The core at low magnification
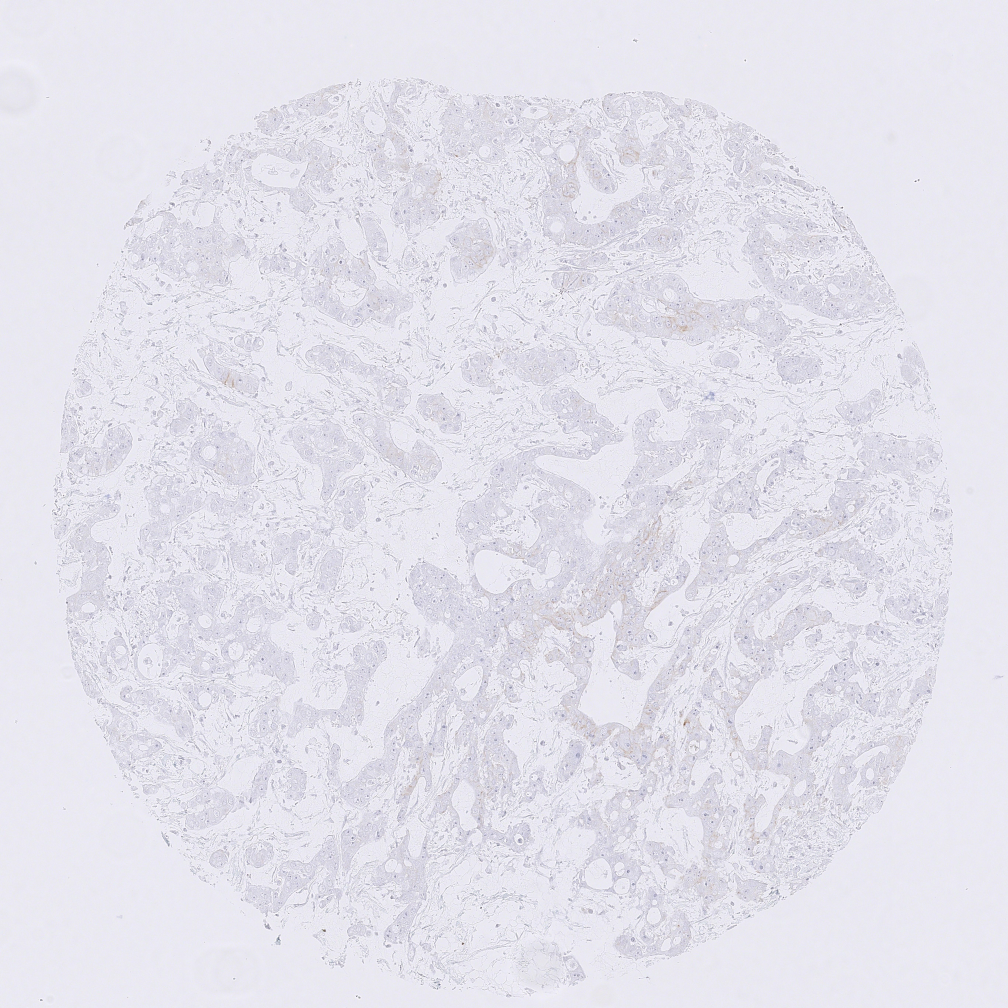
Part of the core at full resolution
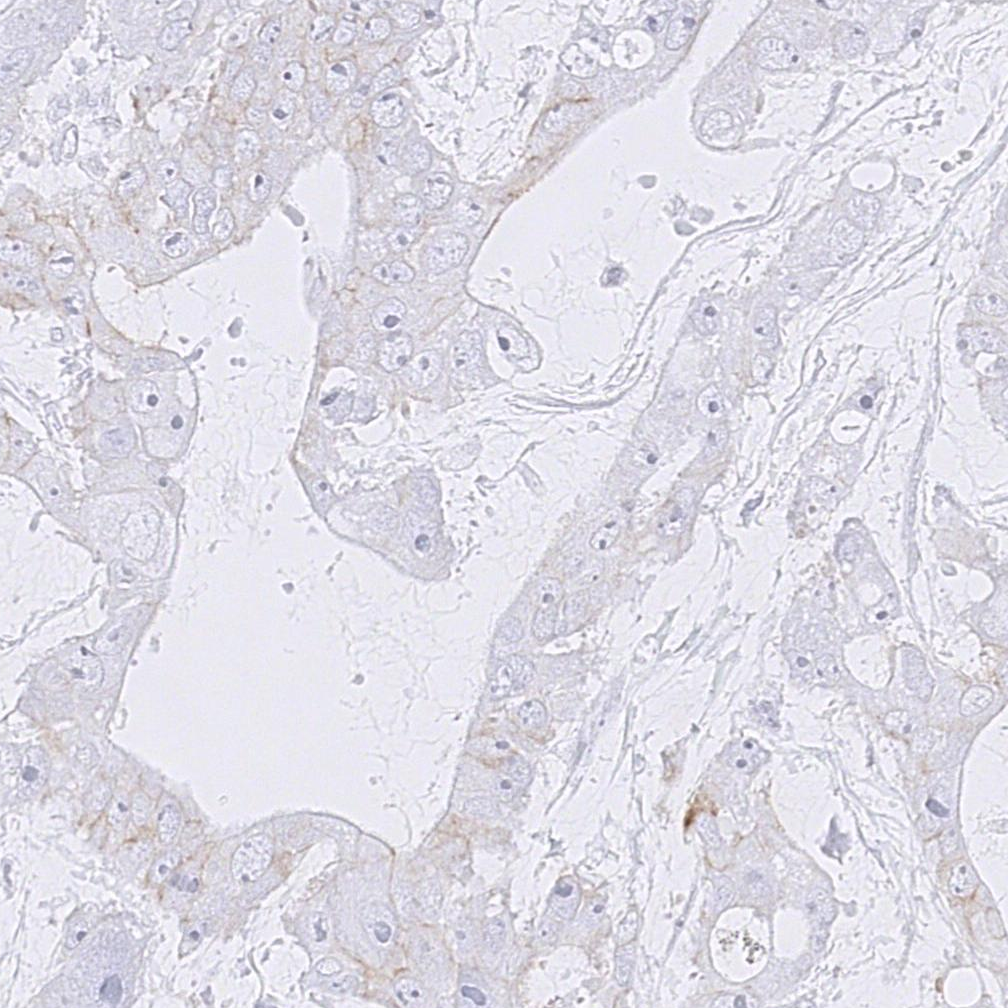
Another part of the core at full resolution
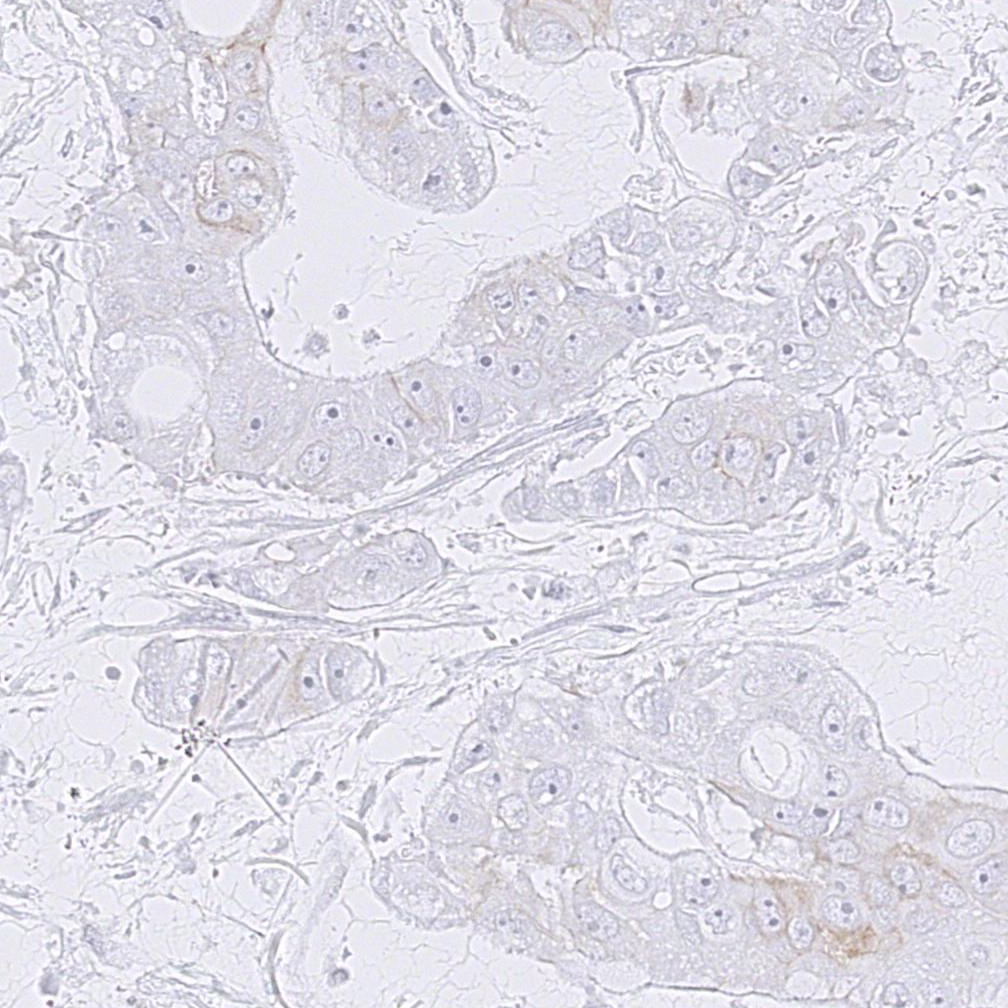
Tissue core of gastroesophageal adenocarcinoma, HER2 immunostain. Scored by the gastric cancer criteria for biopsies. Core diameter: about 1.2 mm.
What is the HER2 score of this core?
Negative for HER2 by immunohistochemistry (score 0).